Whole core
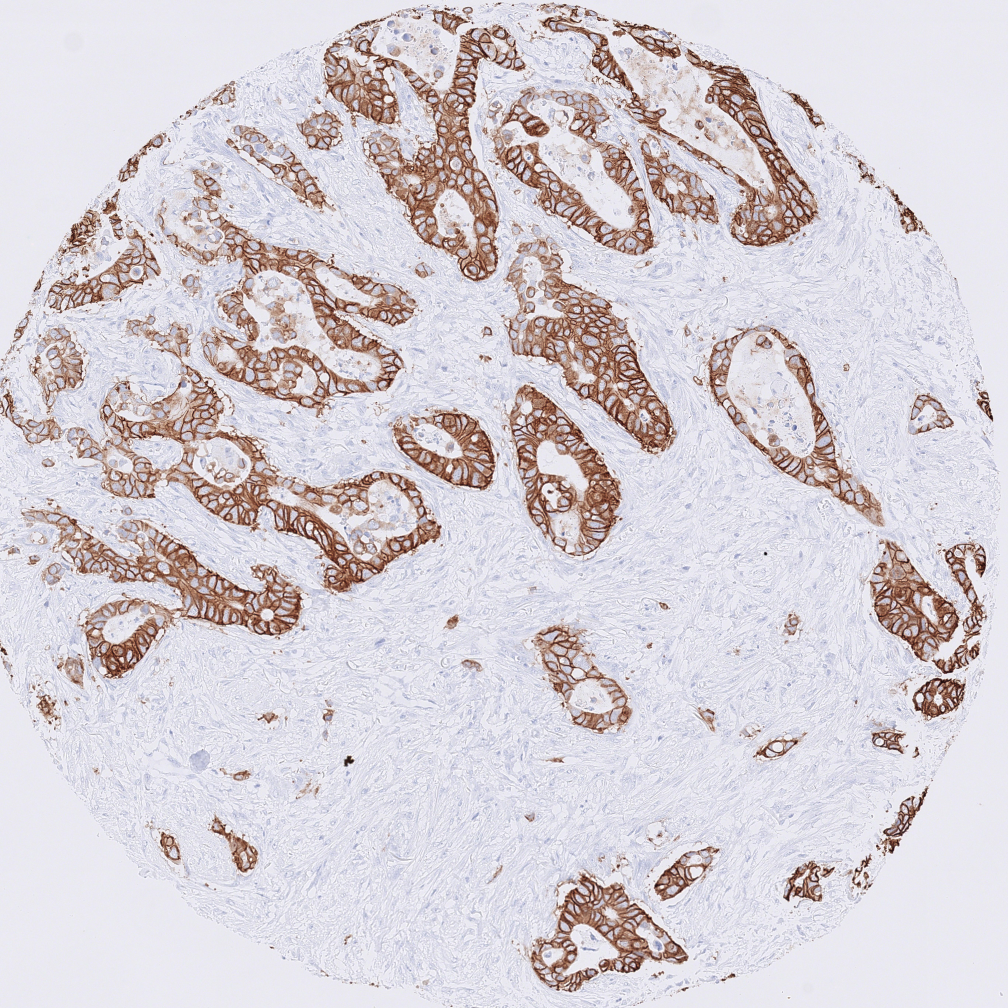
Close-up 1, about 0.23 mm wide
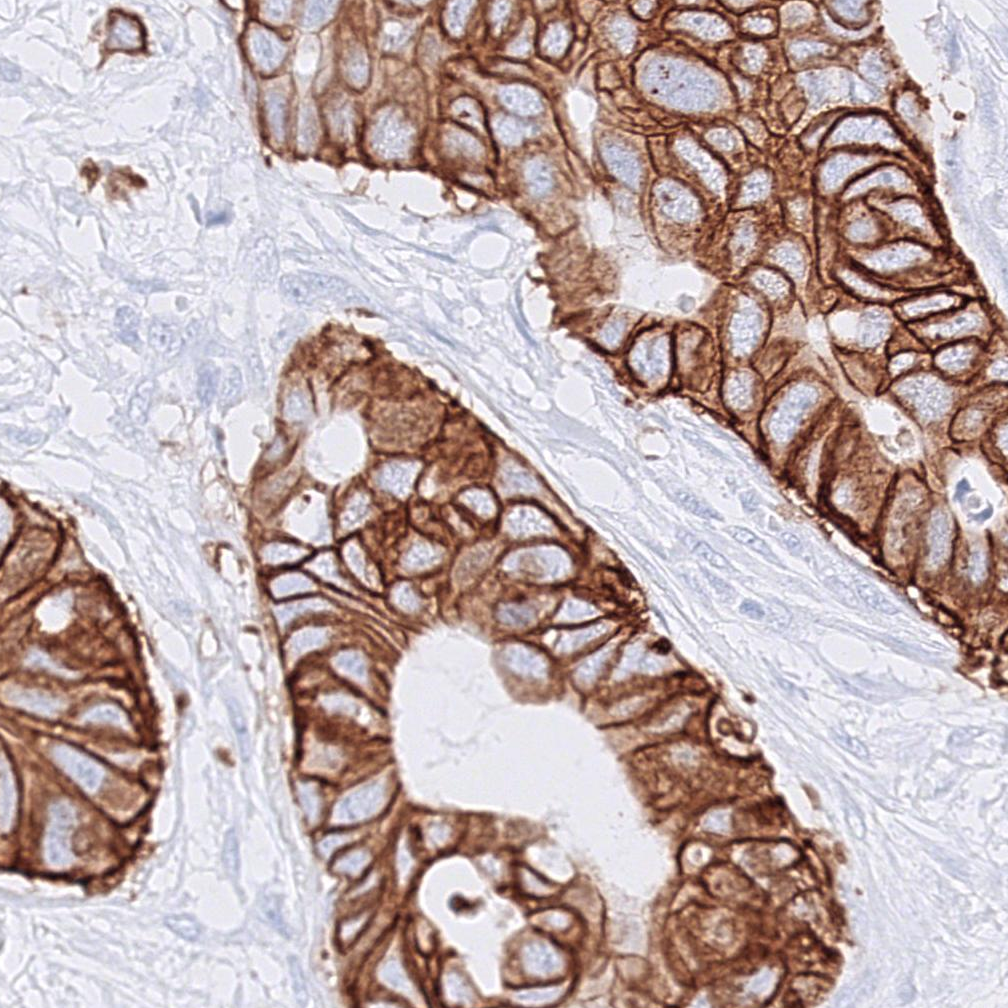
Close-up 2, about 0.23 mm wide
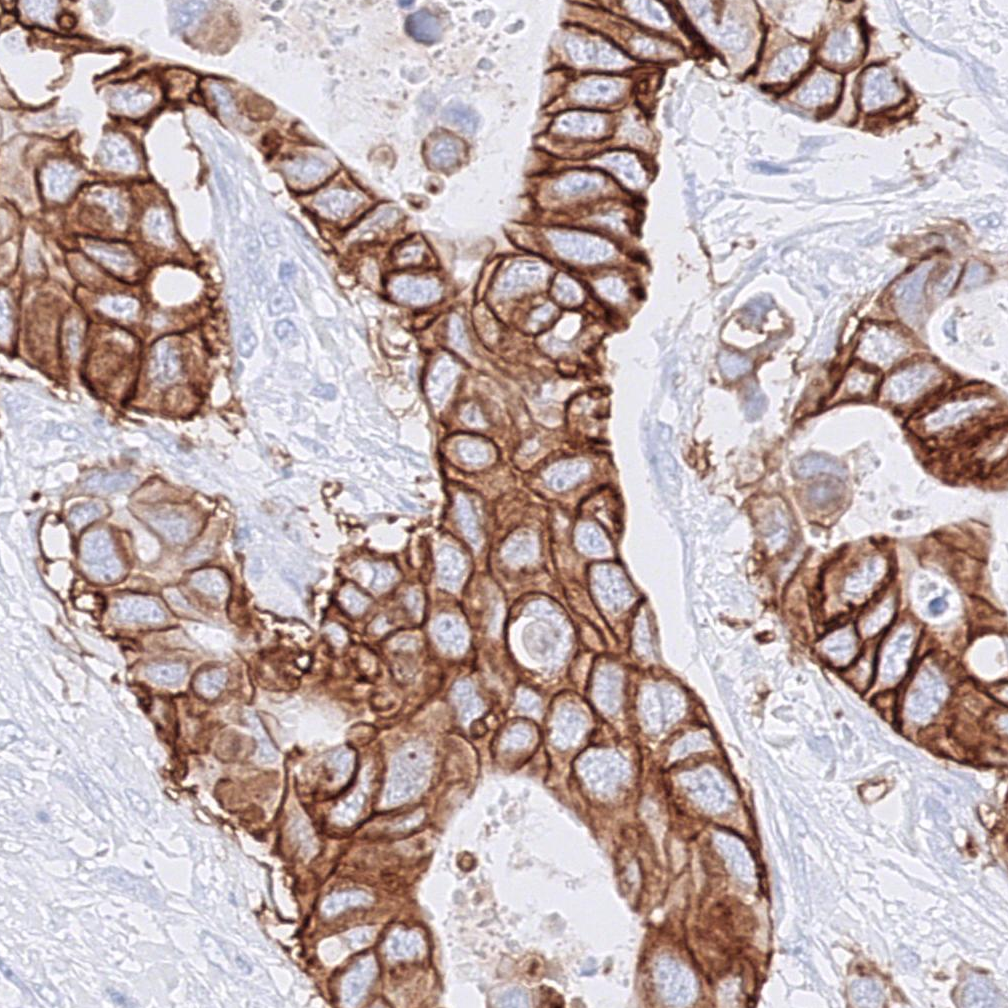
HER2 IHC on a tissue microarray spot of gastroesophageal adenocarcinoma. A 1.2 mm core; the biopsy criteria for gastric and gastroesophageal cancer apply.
{"her2_score": "3+", "interpretation": "positive"}